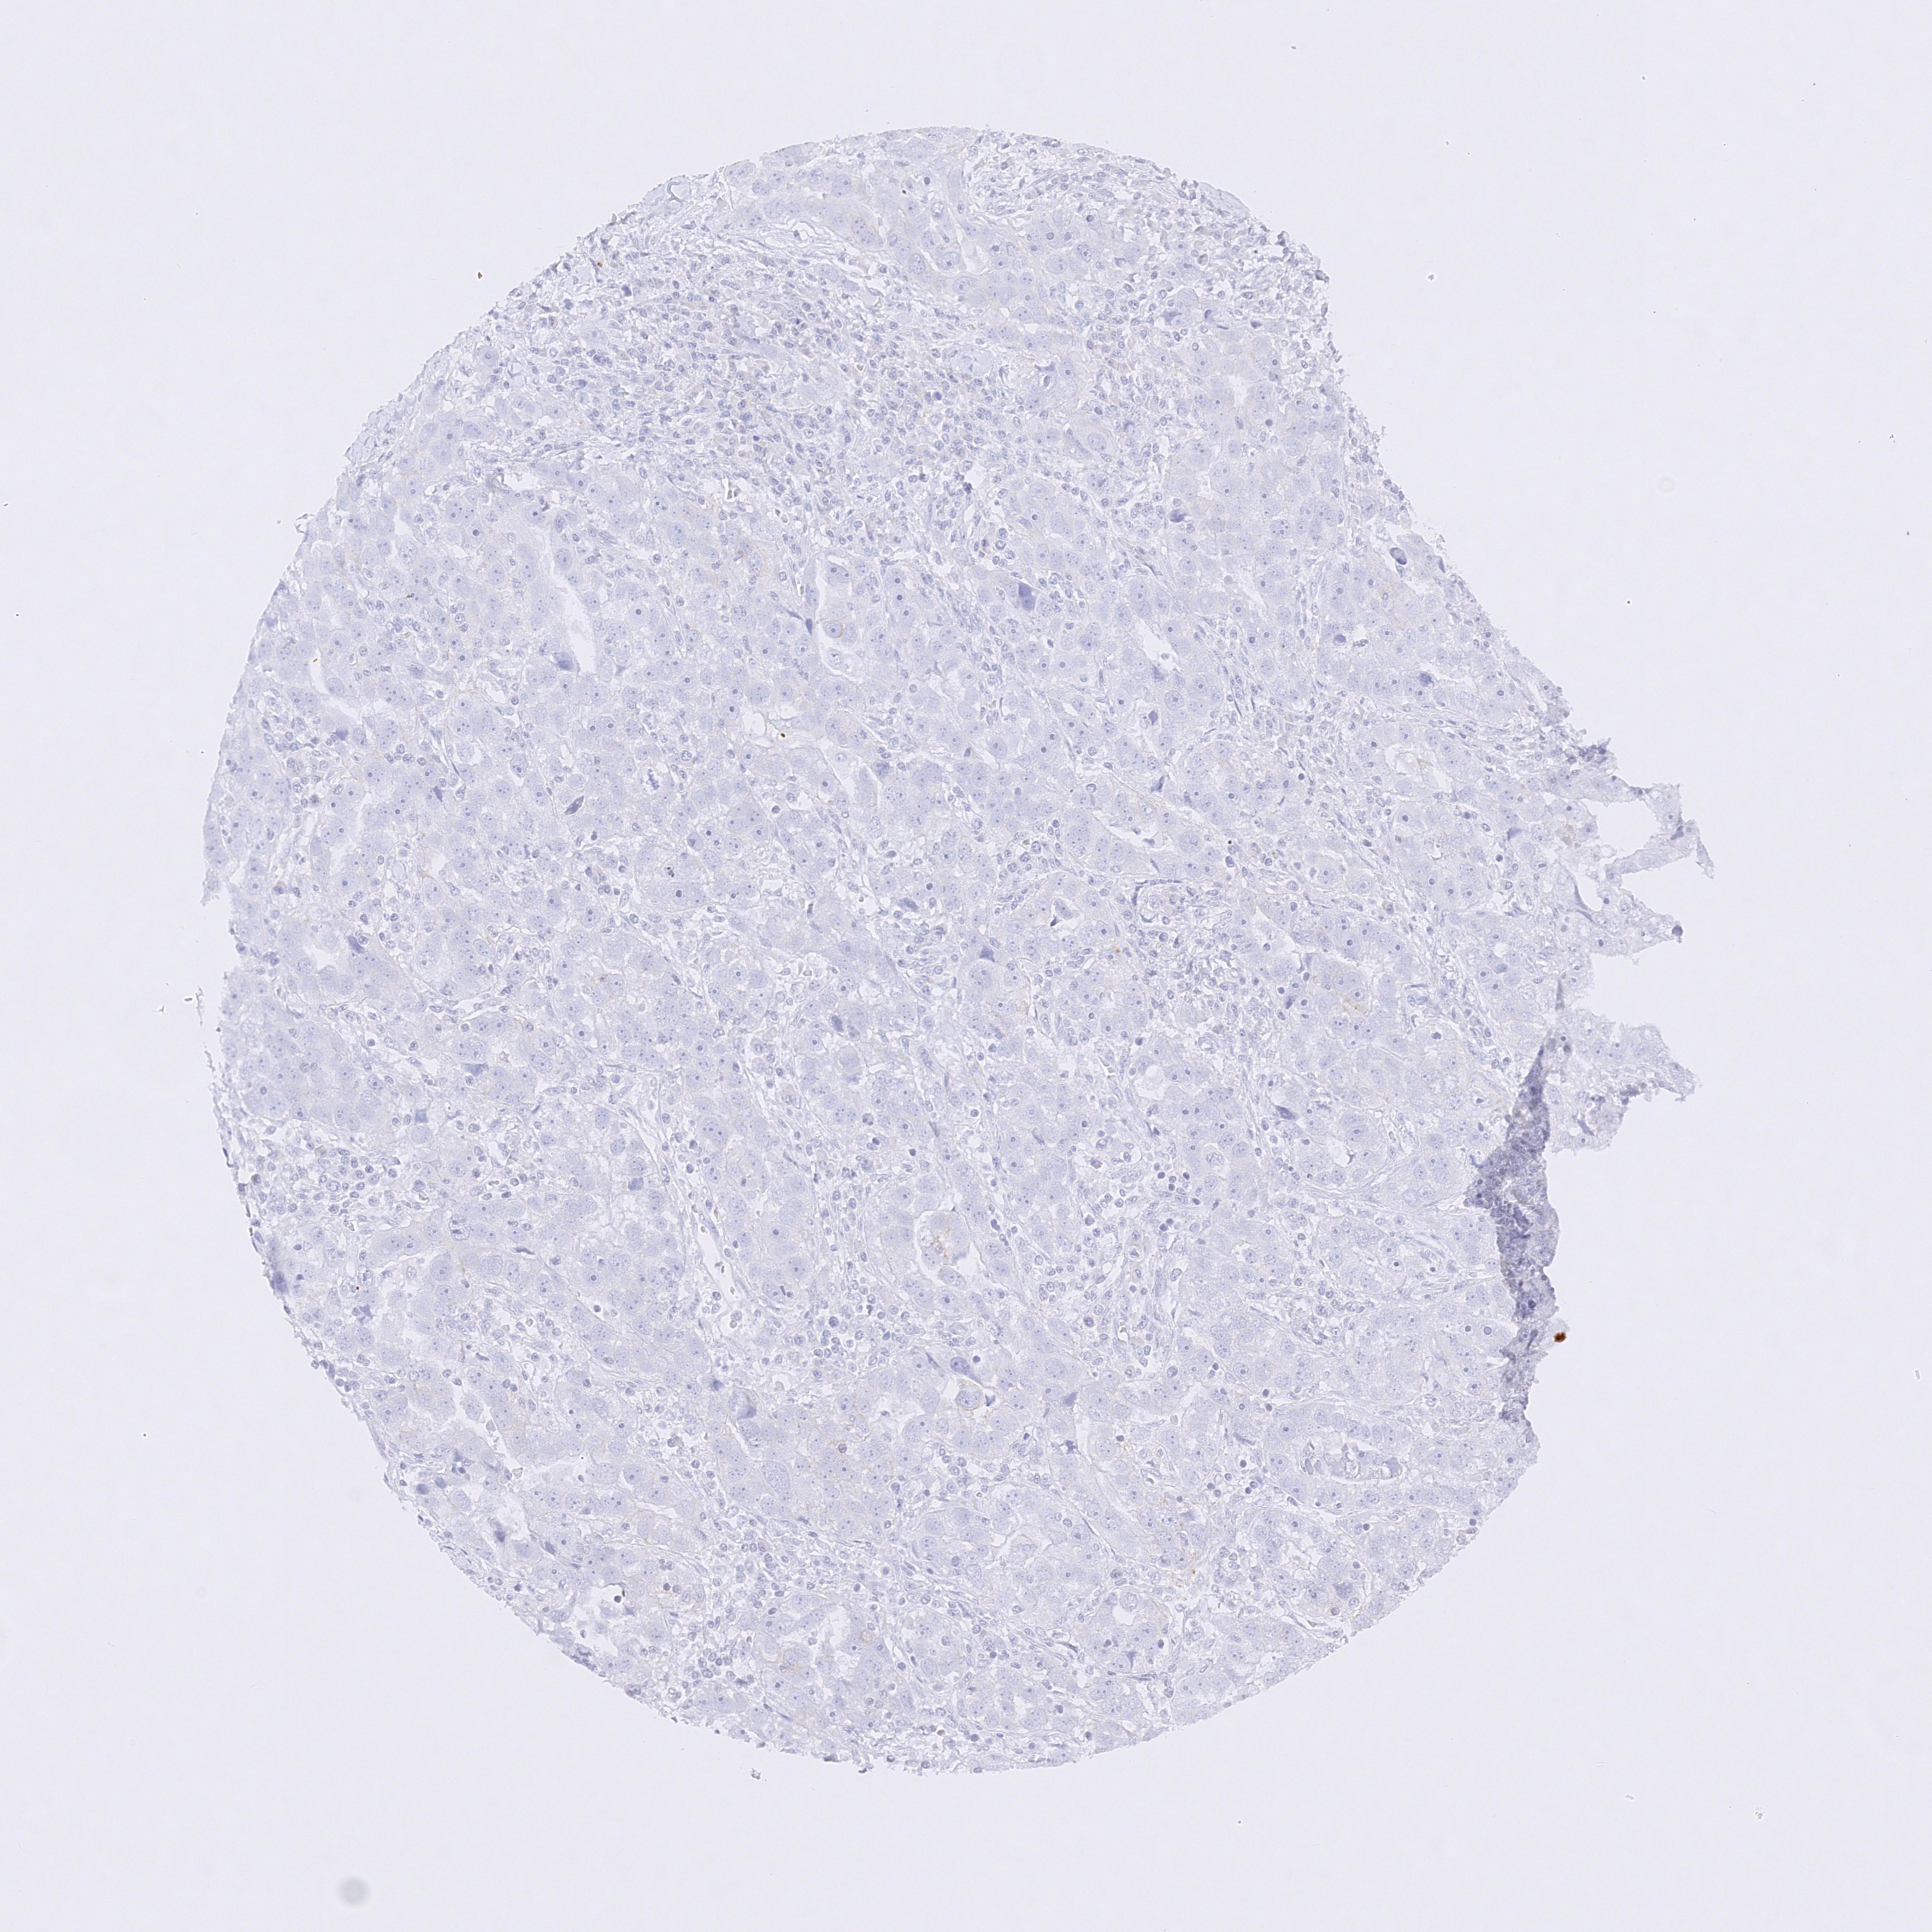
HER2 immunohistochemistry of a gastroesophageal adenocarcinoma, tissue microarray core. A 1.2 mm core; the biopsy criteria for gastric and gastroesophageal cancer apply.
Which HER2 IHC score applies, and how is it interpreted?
Score 0, which is negative.